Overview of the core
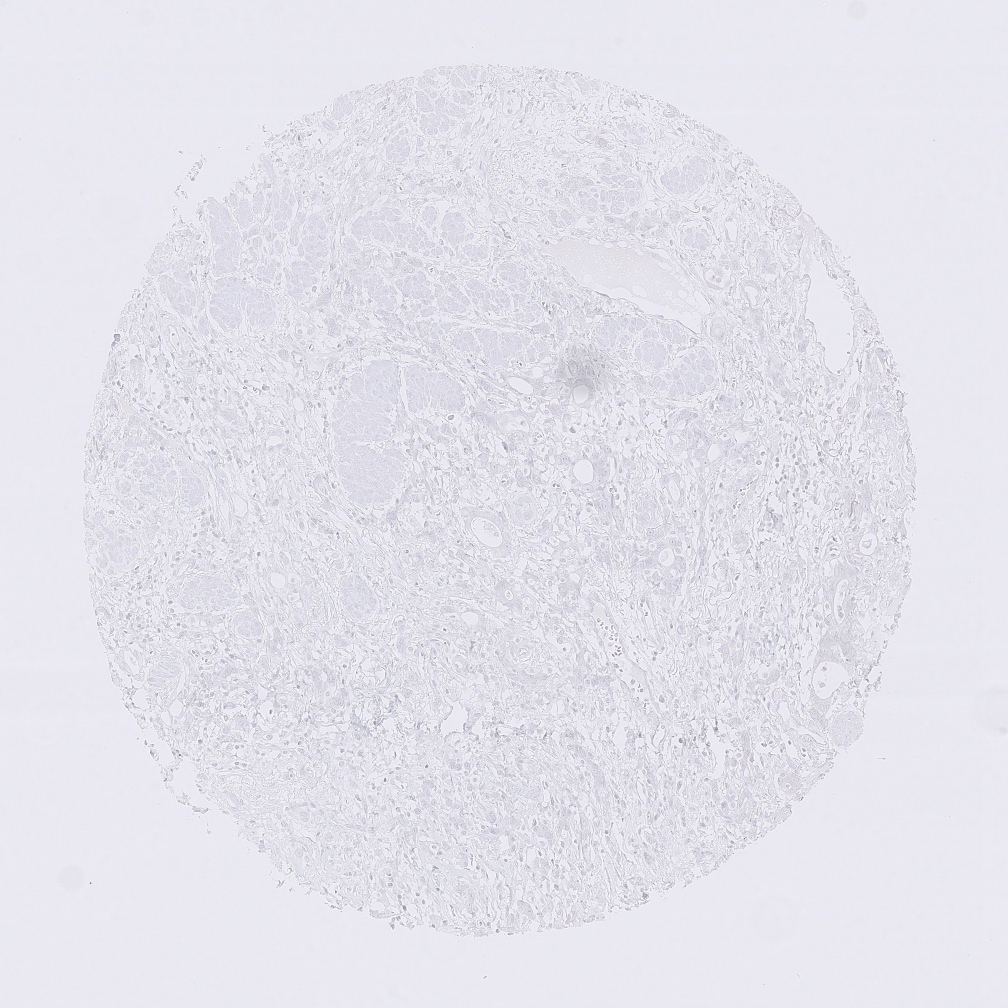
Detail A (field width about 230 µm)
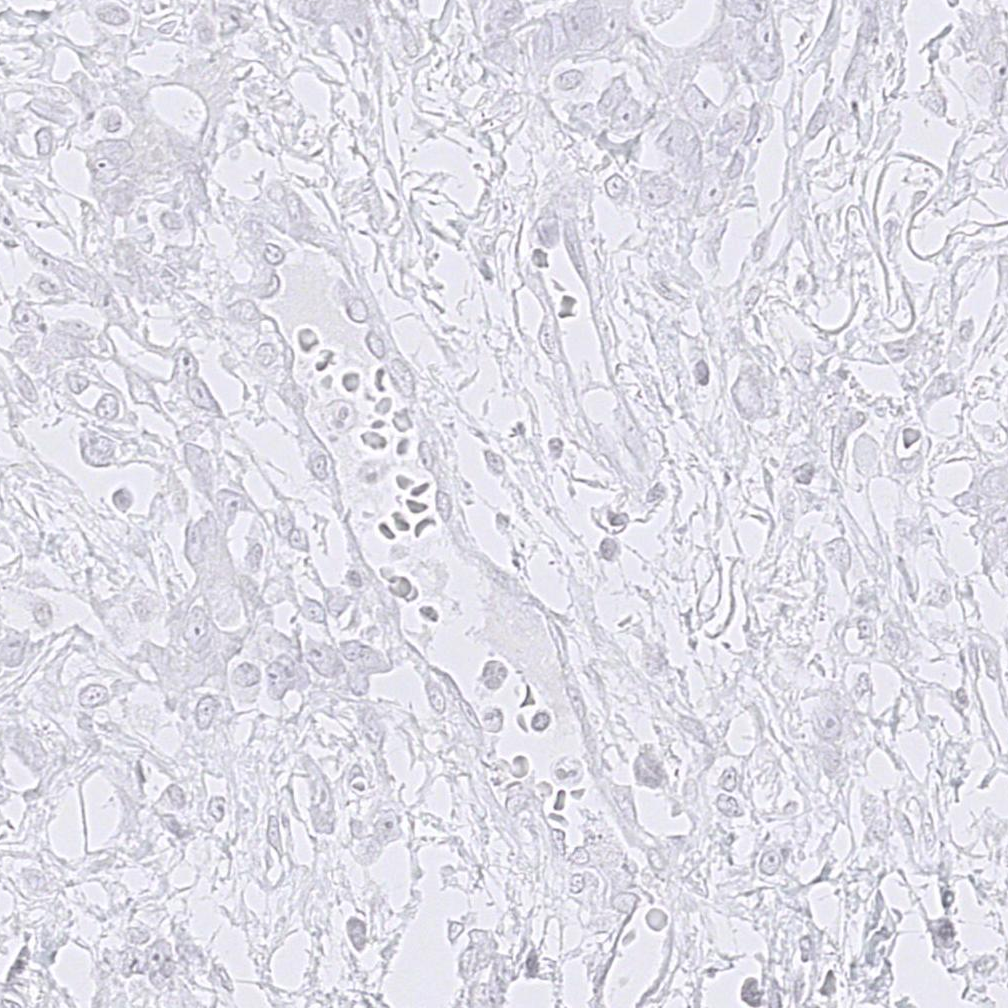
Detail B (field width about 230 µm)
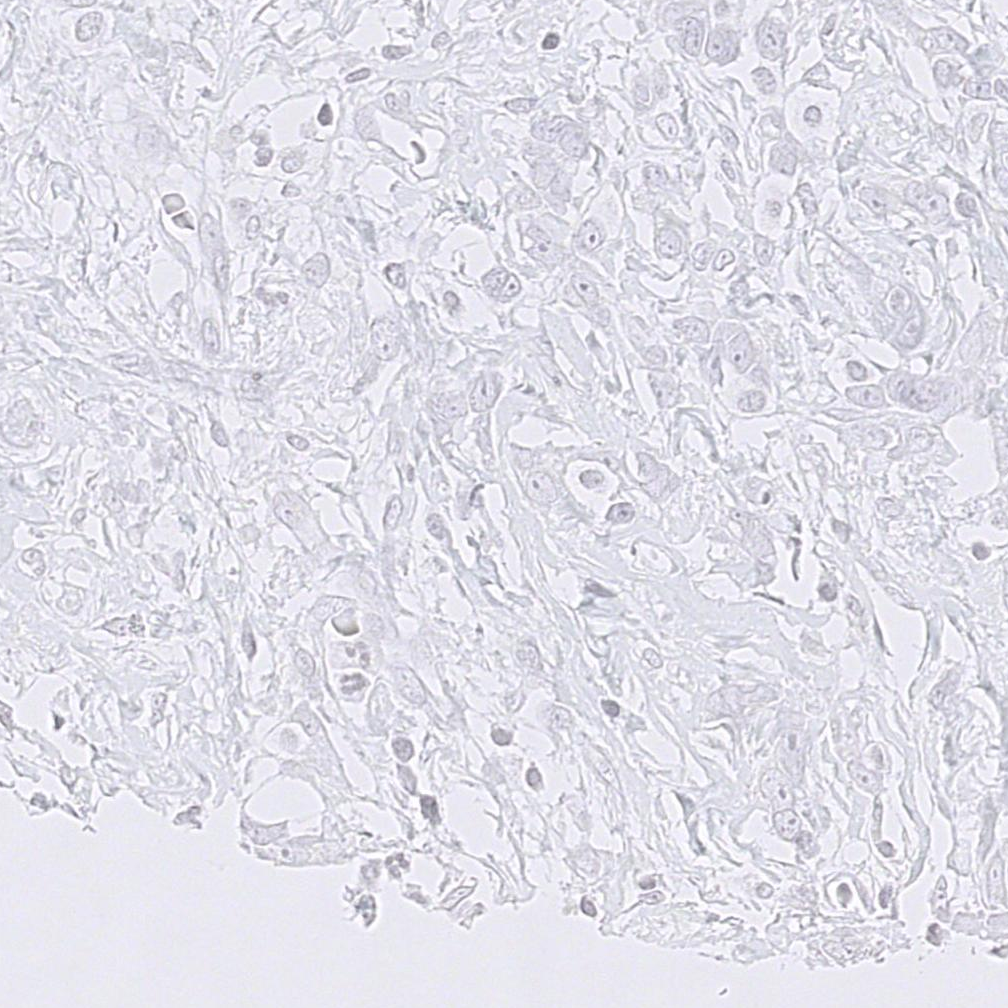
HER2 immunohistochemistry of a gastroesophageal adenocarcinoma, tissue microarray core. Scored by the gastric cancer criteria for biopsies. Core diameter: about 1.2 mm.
HER2 IHC score 0, defined as no membrane staining, or staining in fewer than 5 tumor cells. The result is negative.